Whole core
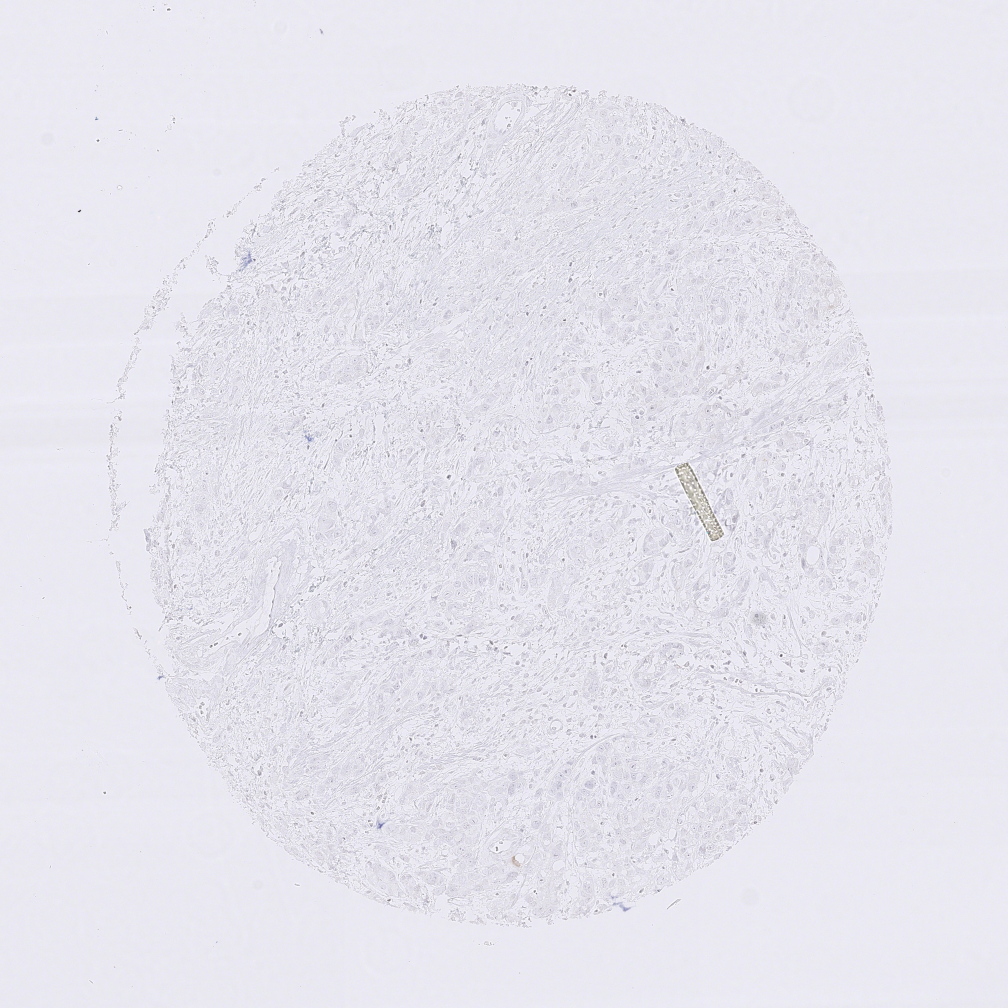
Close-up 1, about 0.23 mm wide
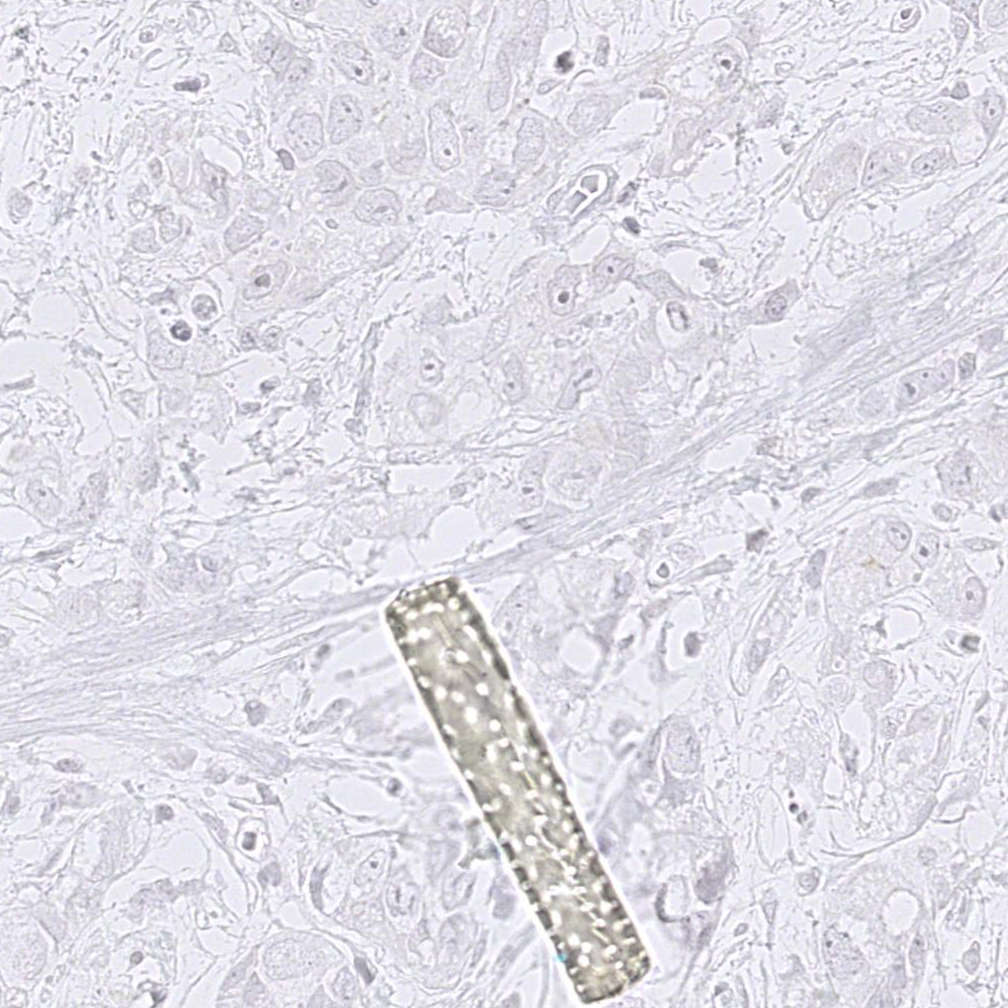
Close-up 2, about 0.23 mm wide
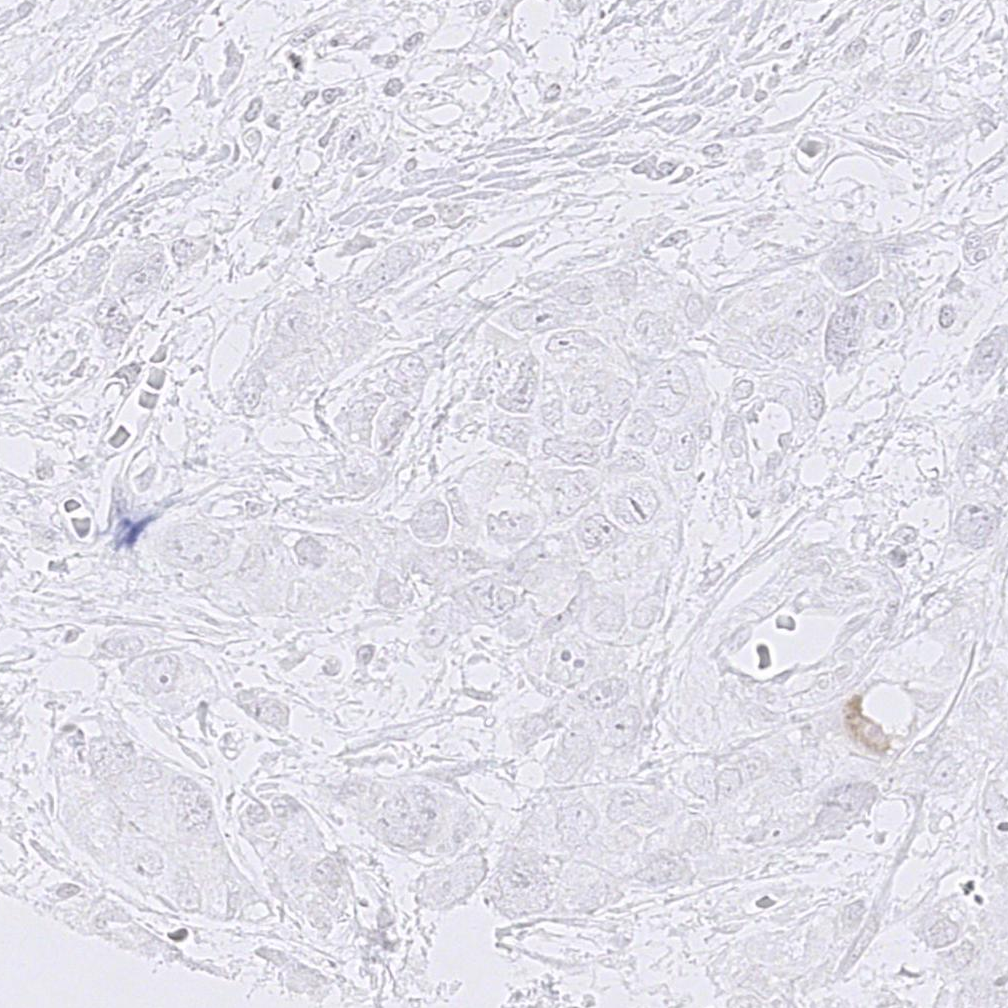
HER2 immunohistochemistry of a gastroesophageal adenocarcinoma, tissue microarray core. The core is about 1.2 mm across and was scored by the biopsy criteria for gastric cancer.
HER2 IHC score: 0
Interpretation: negative